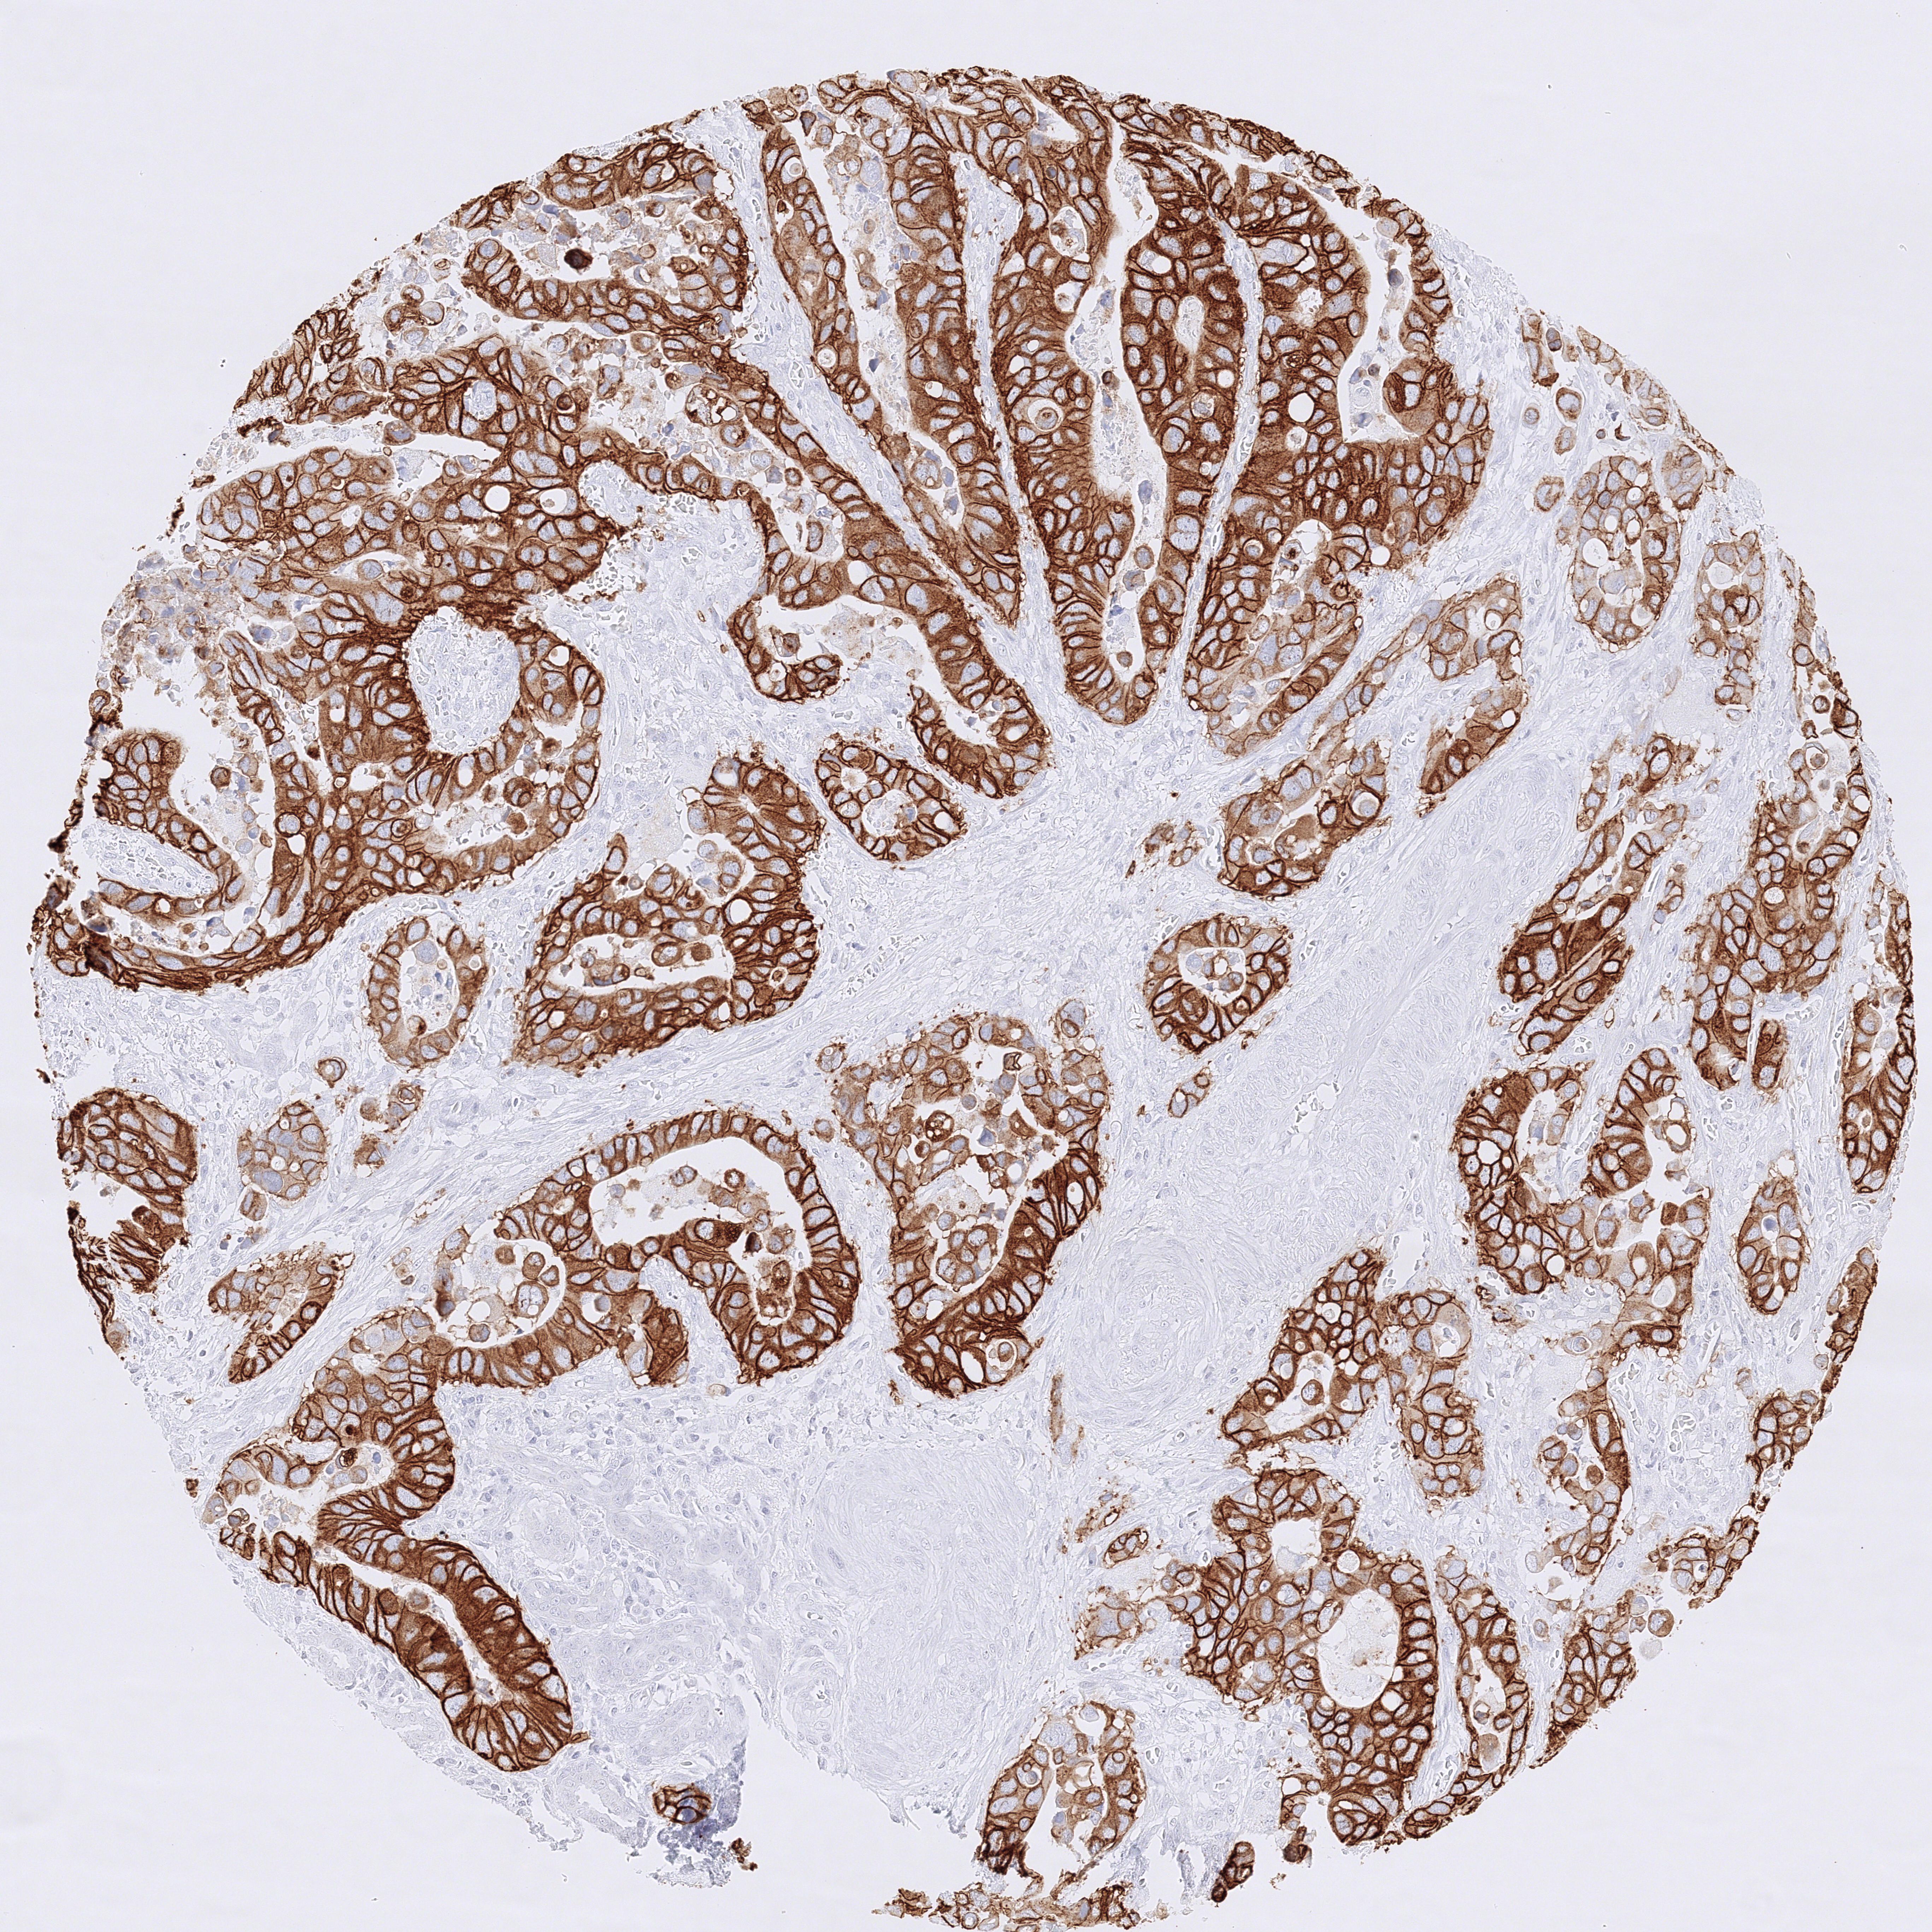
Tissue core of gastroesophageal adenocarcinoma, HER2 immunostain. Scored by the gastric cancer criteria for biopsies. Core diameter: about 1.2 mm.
HER2 IHC score: 3+, positive. This score means a cluster of 5 or more tumor cells with strong membrane staining, complete, basolateral or lateral.